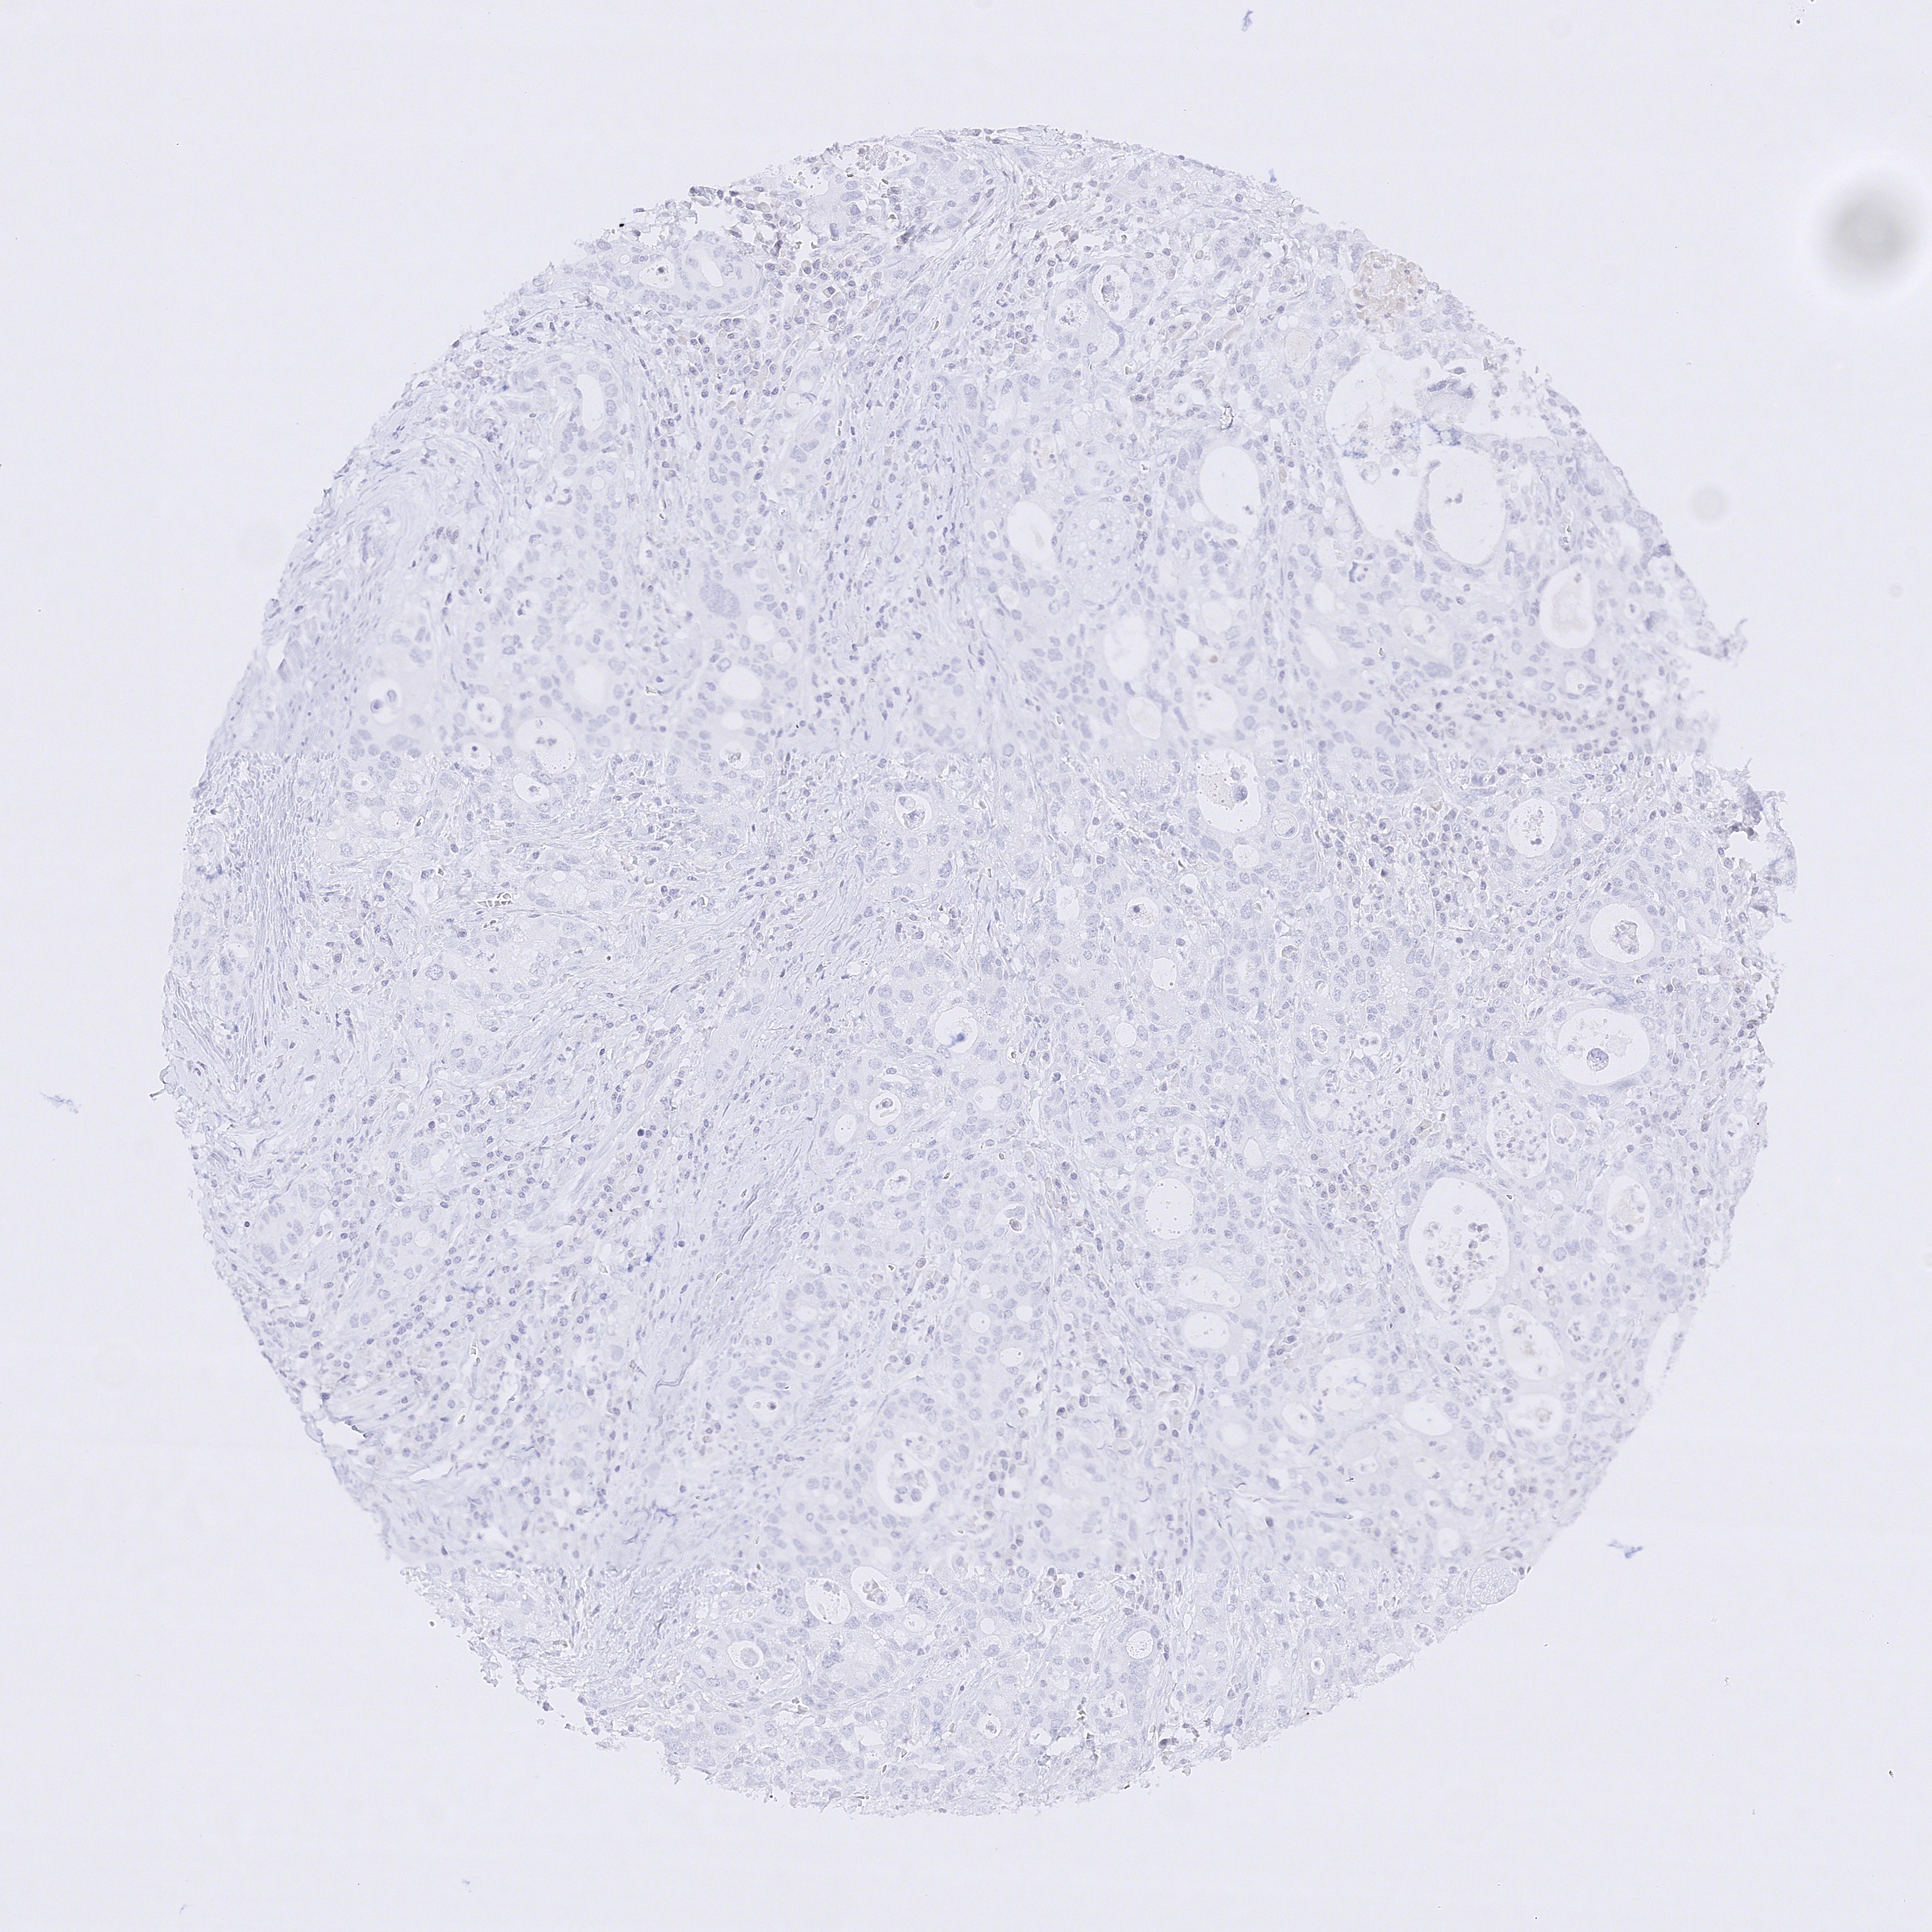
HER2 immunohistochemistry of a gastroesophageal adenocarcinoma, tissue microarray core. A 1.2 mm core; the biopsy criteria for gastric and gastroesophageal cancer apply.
HER2 score: 0, negative. This score means no group of 5 or more tumor cells with membrane staining.